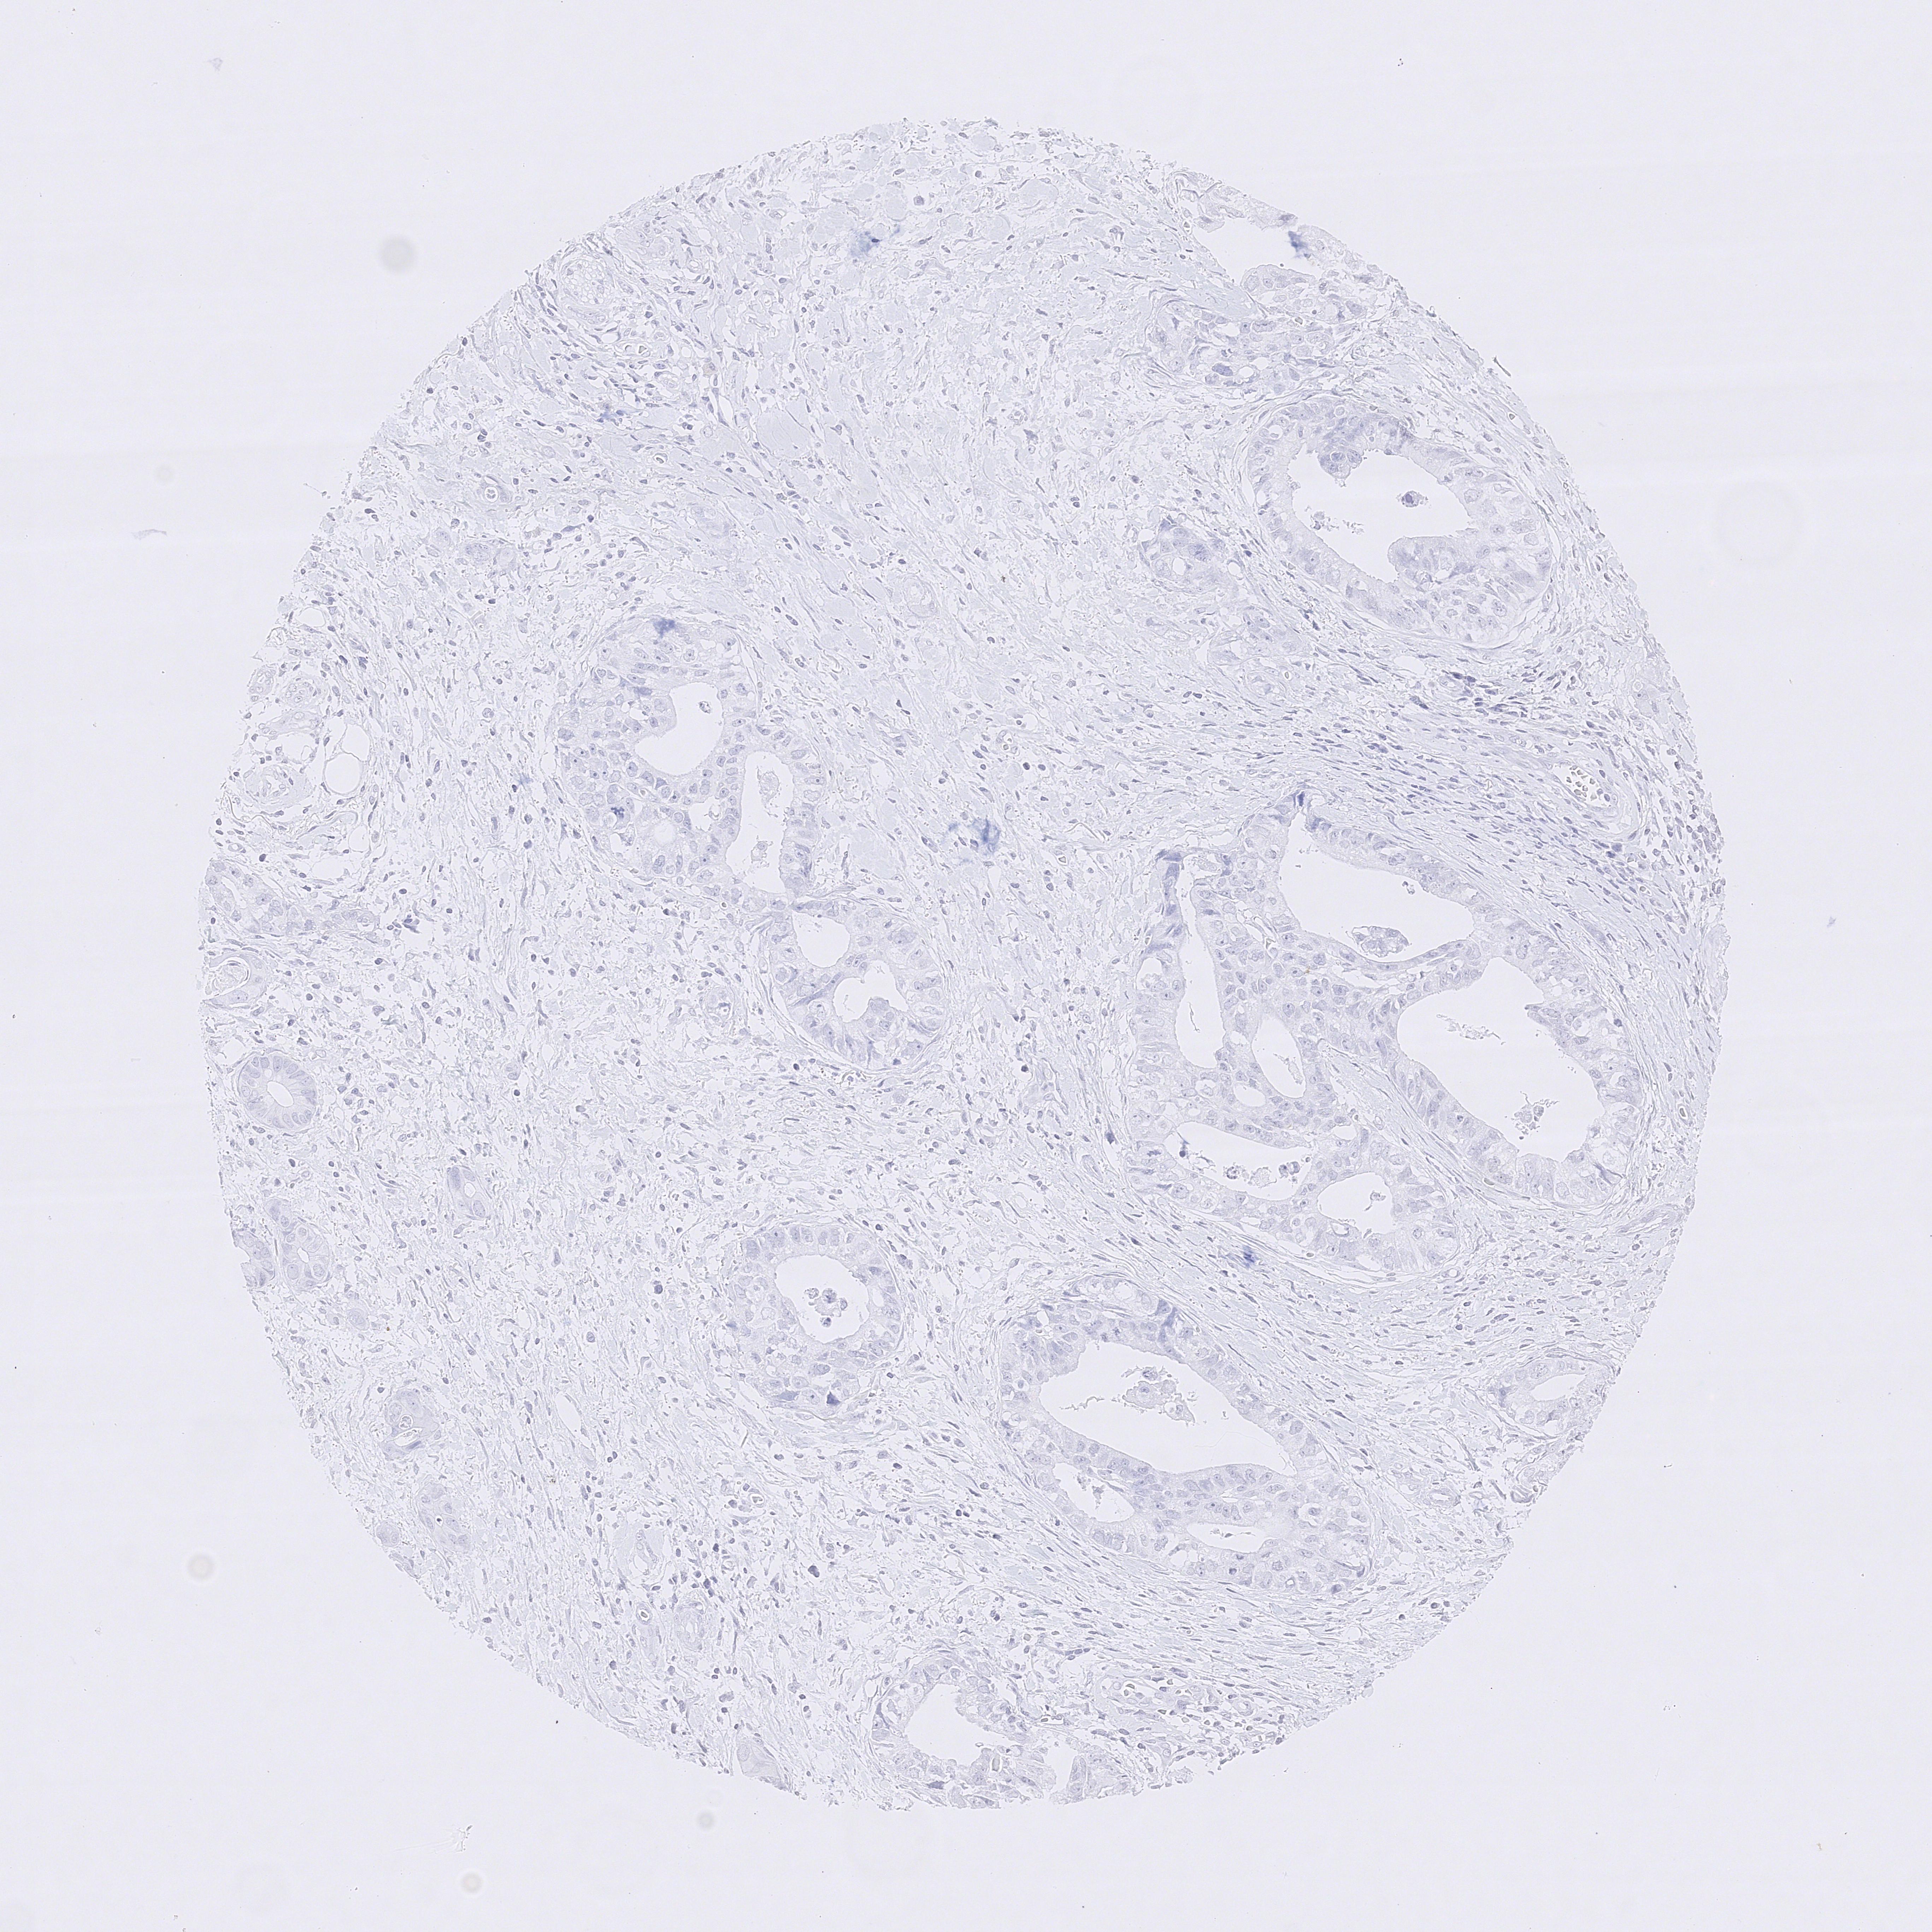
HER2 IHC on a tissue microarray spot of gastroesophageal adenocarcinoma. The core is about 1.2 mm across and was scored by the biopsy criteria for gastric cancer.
HER2 score: 0
Interpretation: negative